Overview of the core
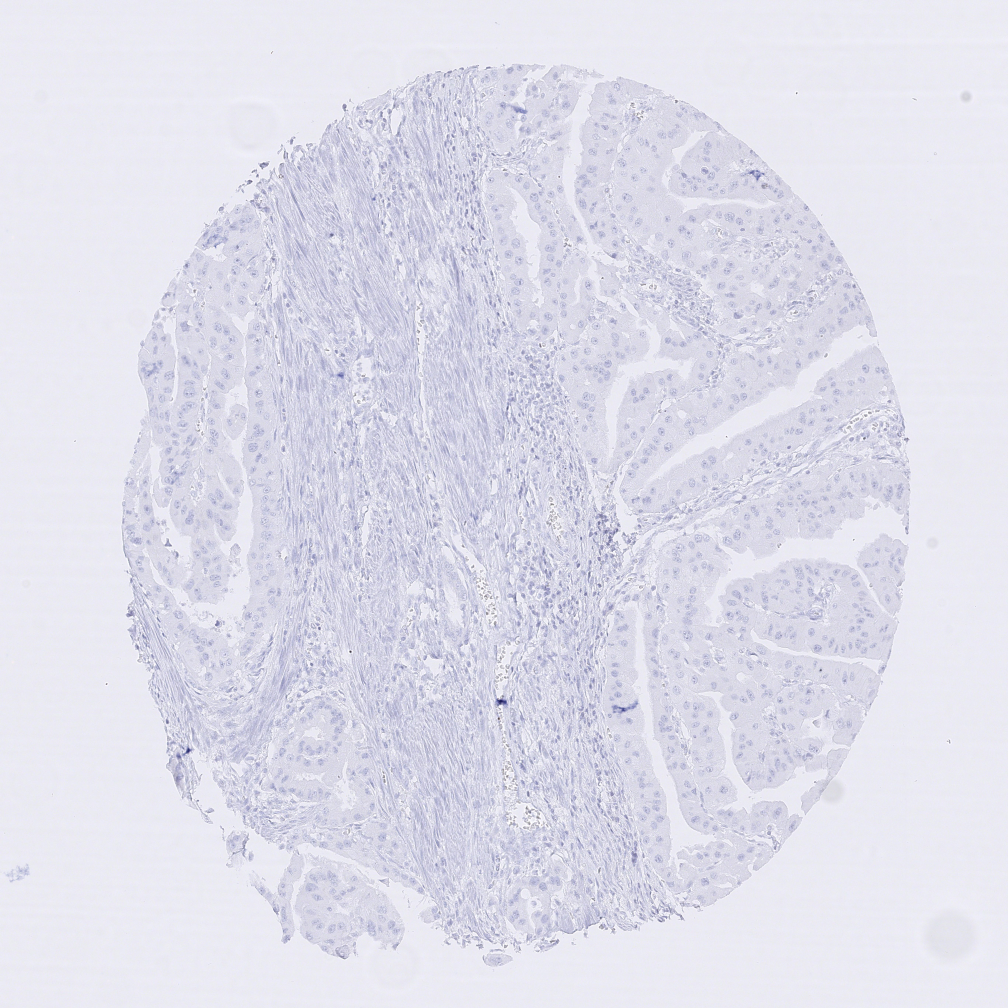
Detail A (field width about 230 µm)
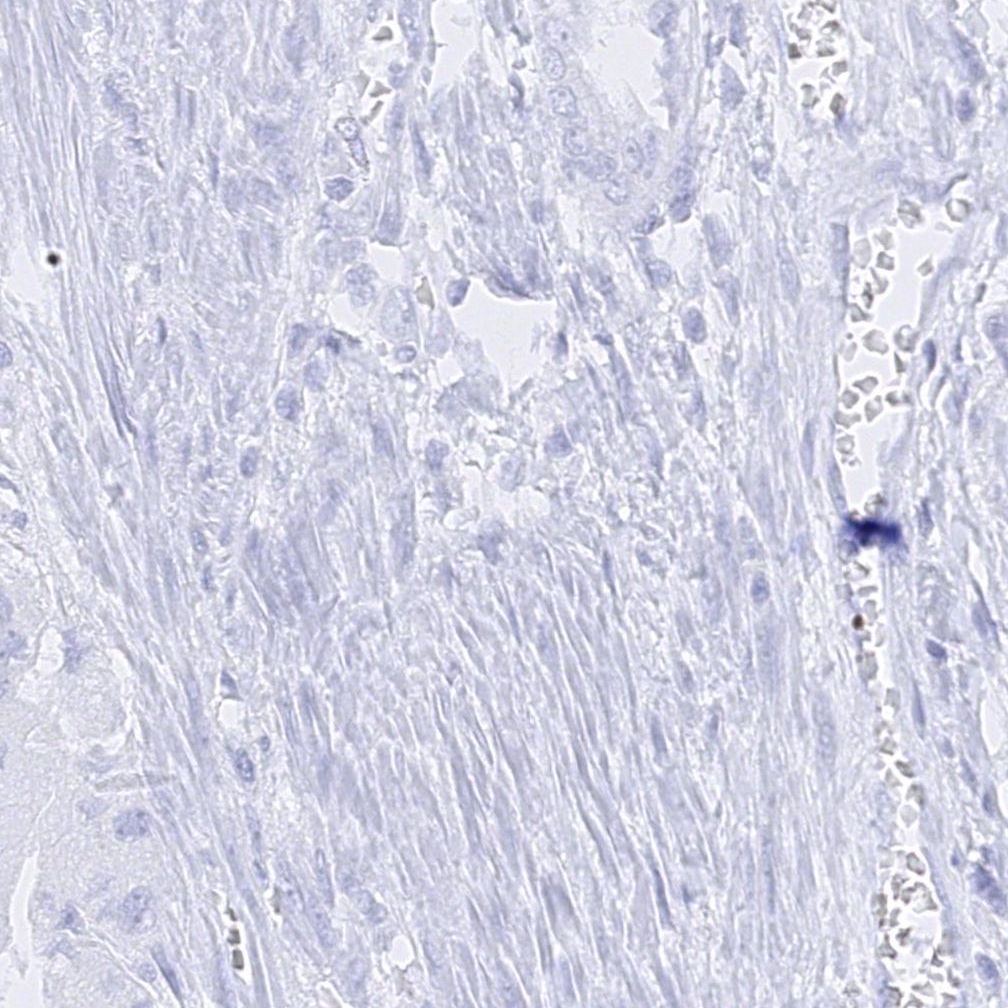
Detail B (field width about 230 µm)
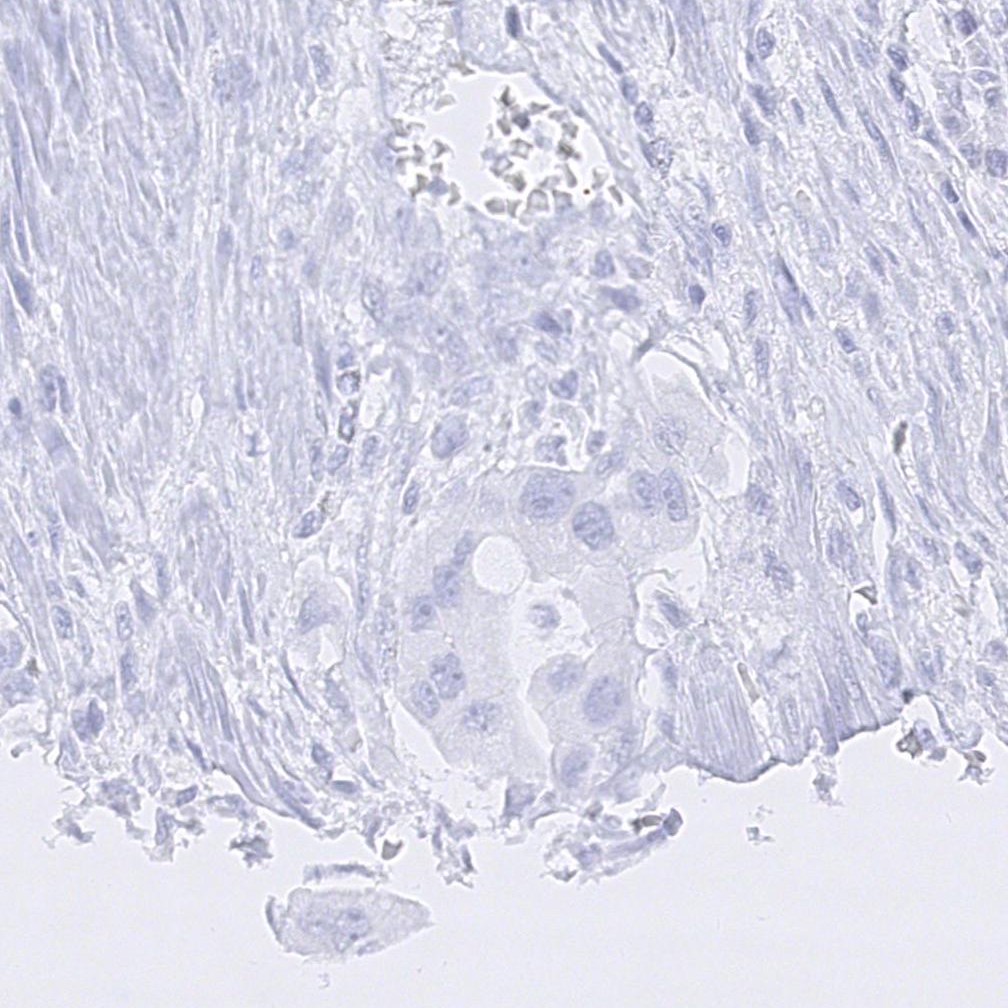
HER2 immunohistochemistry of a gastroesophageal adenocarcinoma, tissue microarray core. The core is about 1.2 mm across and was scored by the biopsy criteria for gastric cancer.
IHC score: 0
Interpretation: negative